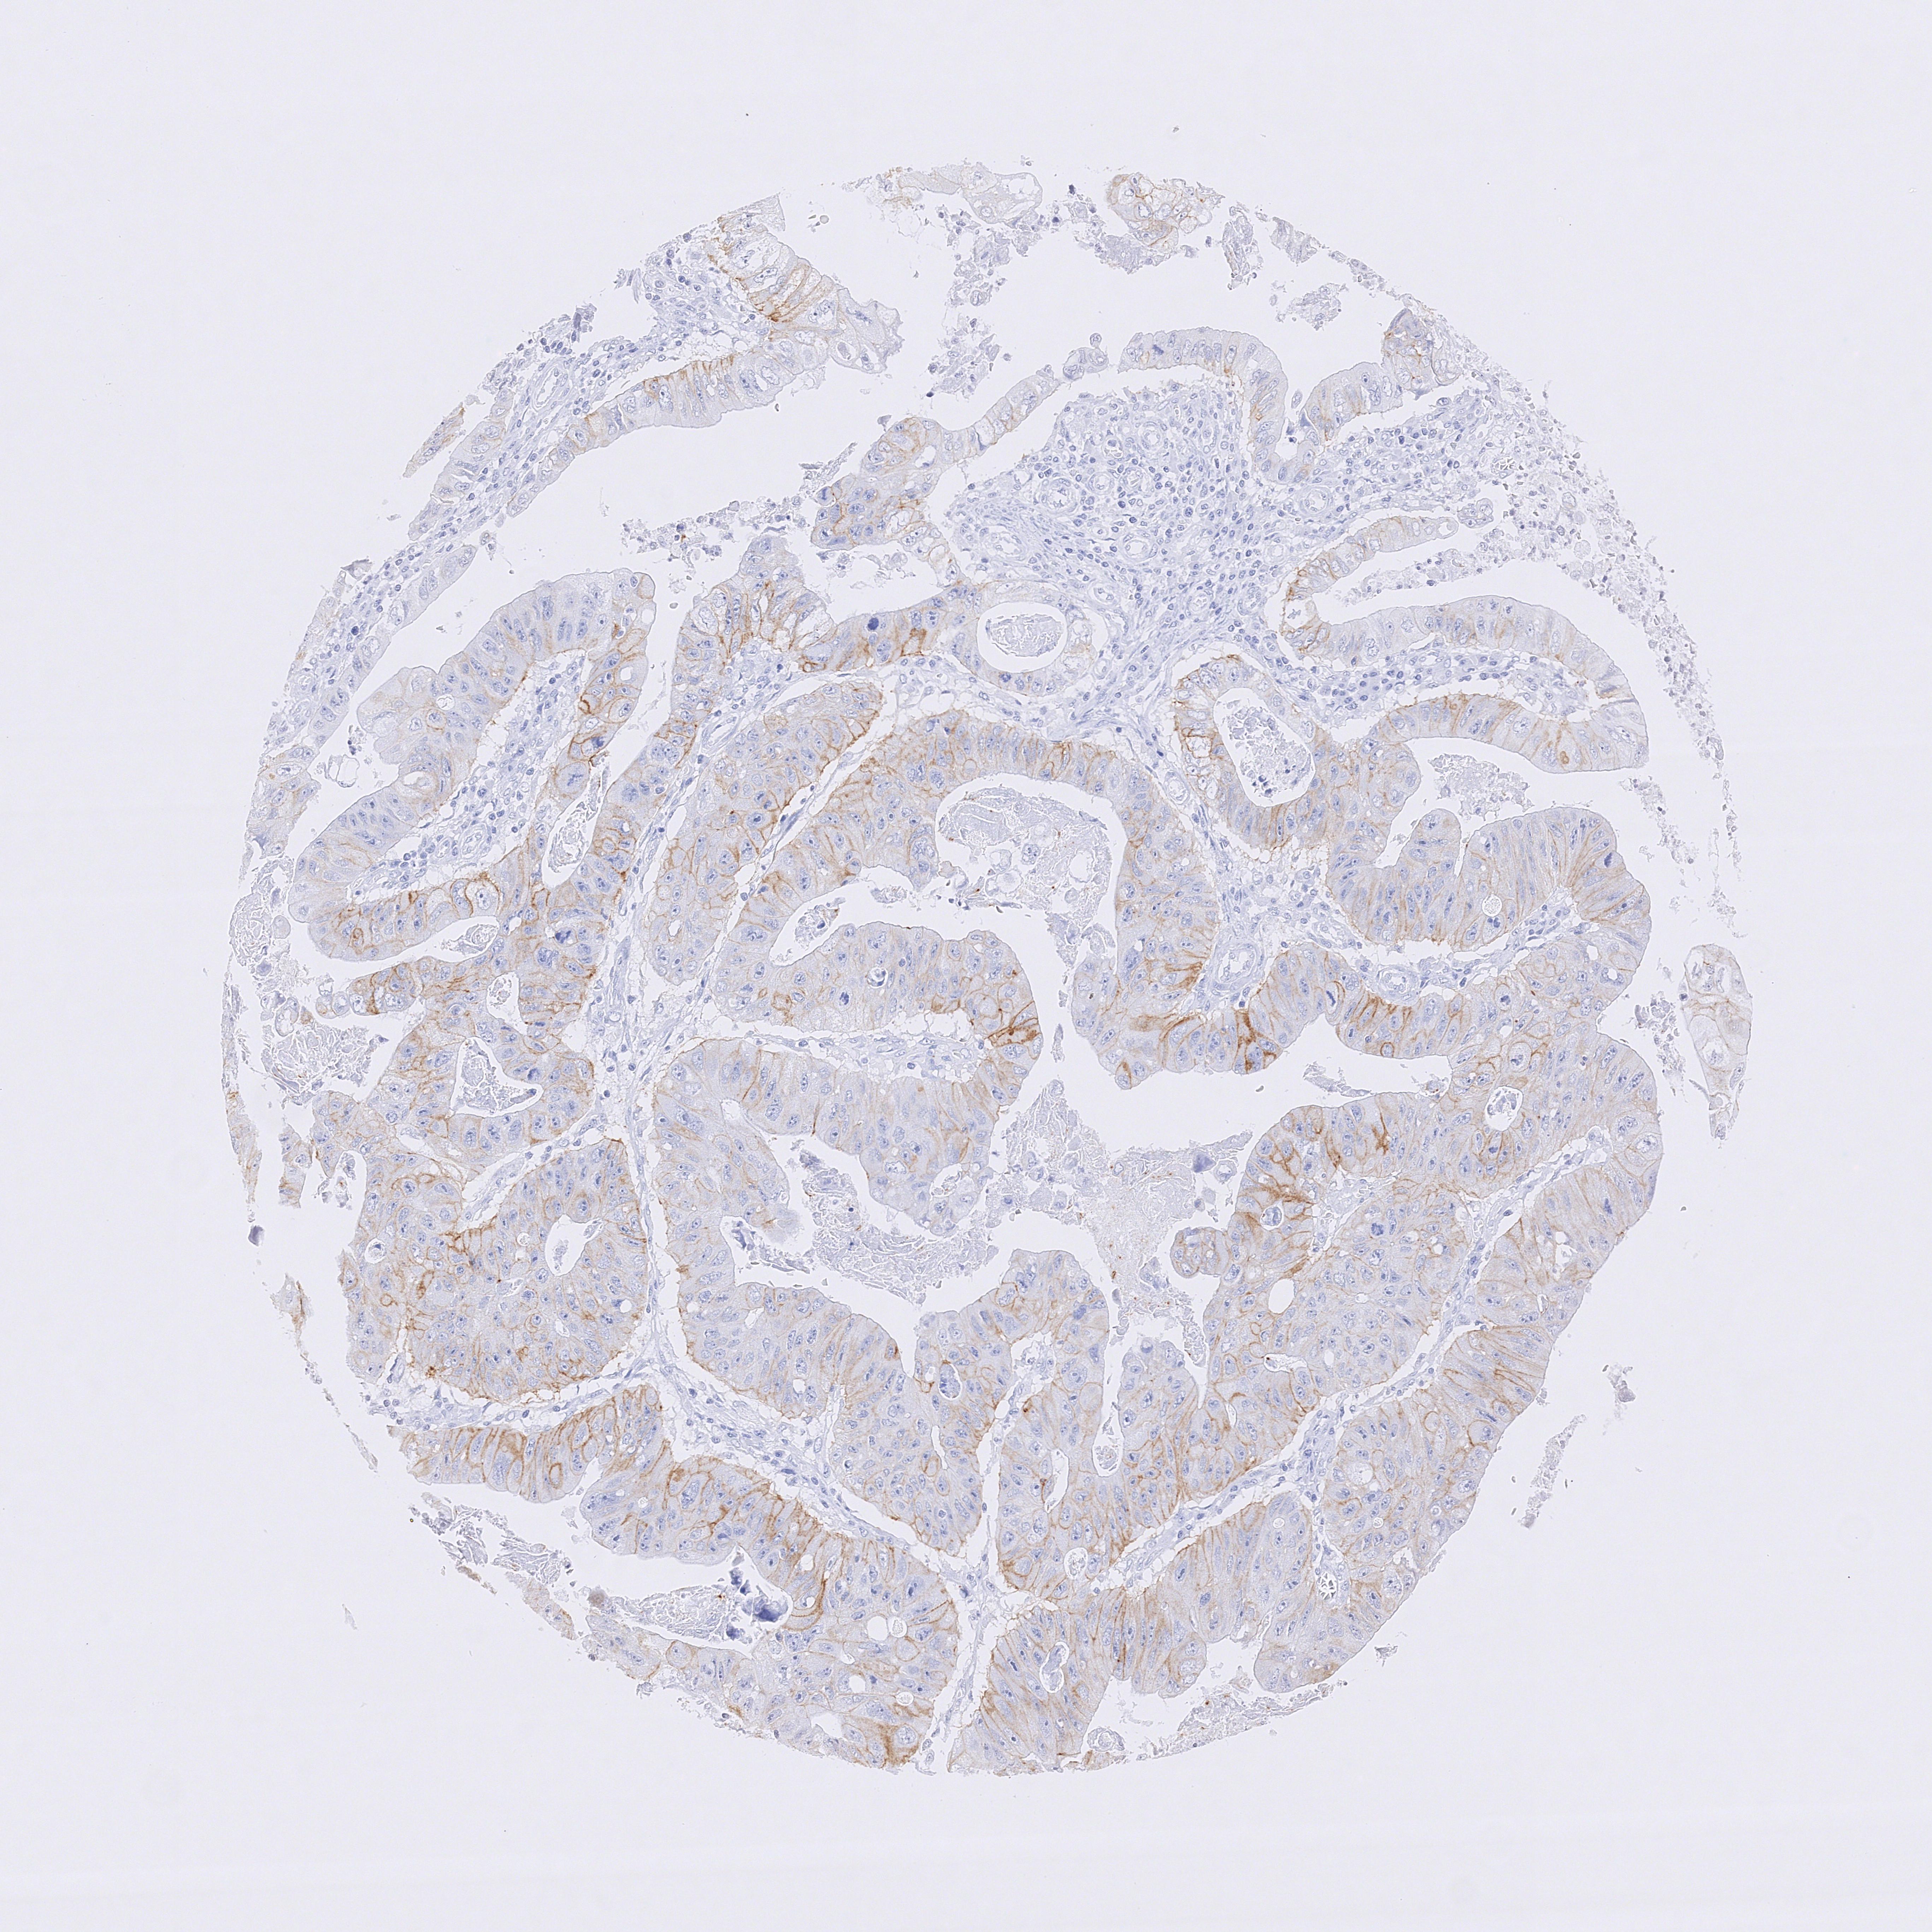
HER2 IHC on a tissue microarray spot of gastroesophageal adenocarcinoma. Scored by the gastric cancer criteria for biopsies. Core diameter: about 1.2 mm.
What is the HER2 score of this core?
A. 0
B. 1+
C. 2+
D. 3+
C. 2+
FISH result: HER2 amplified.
Final HER2 status: positive.